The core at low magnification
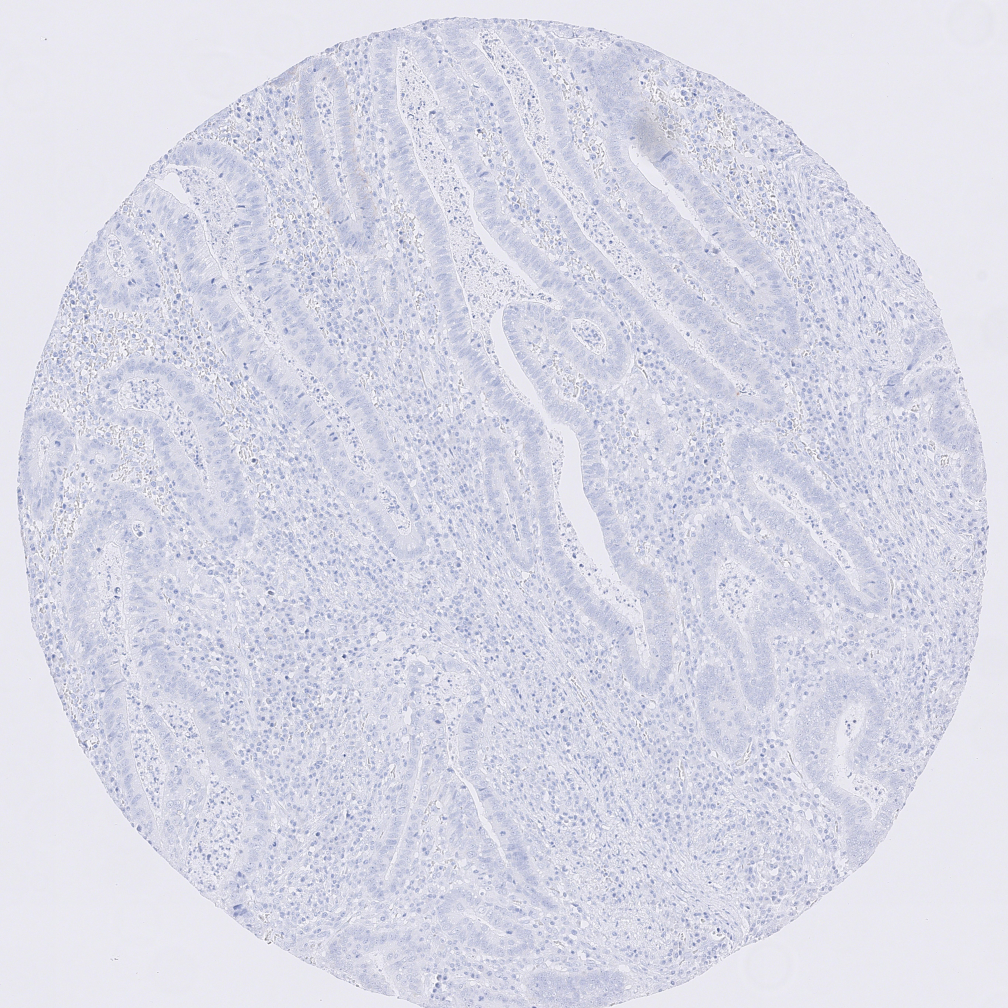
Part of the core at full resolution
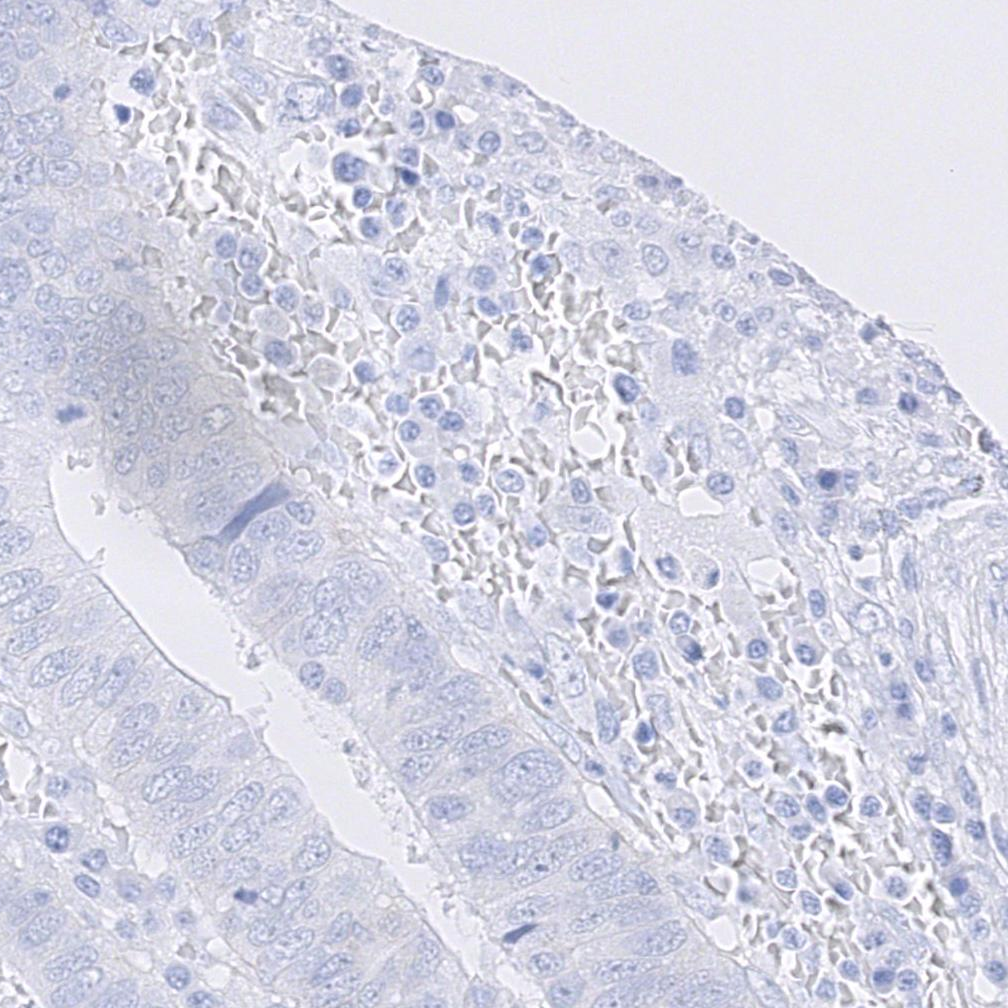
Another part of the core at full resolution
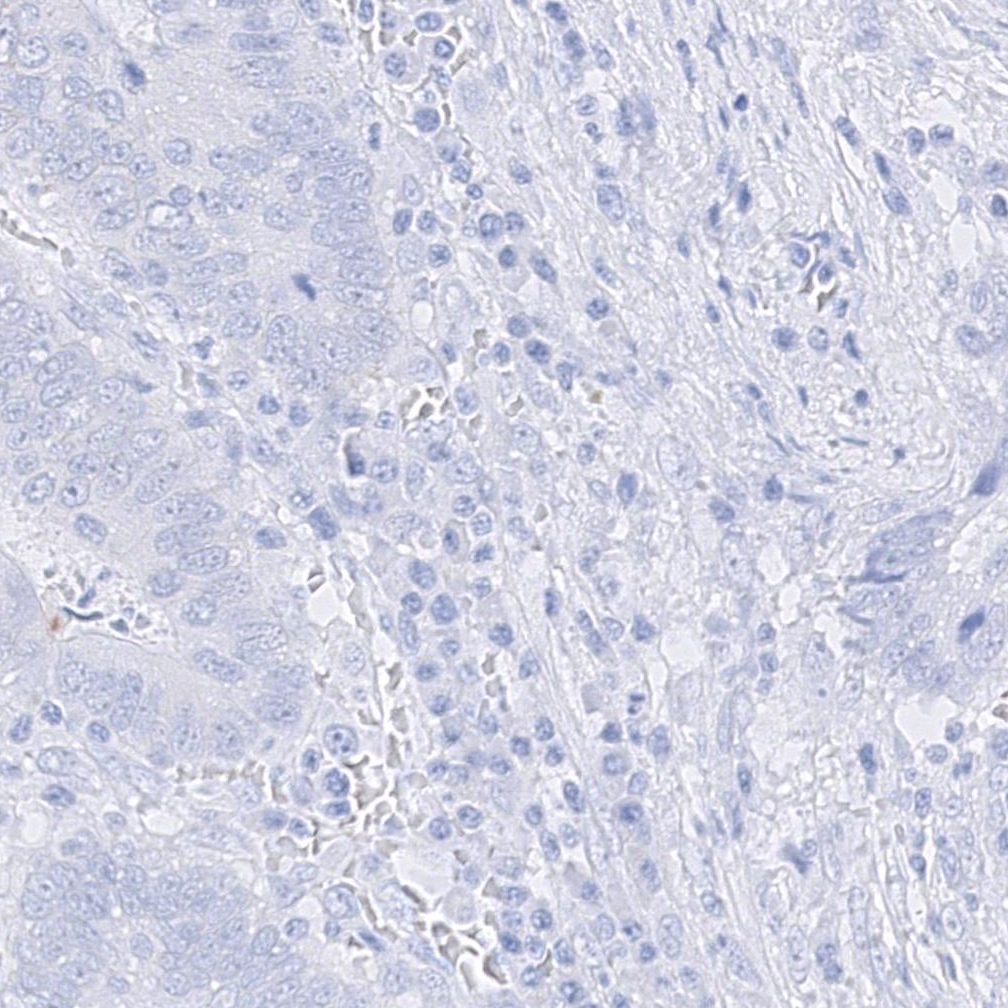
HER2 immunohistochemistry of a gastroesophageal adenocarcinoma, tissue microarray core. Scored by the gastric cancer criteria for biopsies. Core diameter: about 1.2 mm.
{"her2_ihc_score": "0", "interpretation": "negative"}